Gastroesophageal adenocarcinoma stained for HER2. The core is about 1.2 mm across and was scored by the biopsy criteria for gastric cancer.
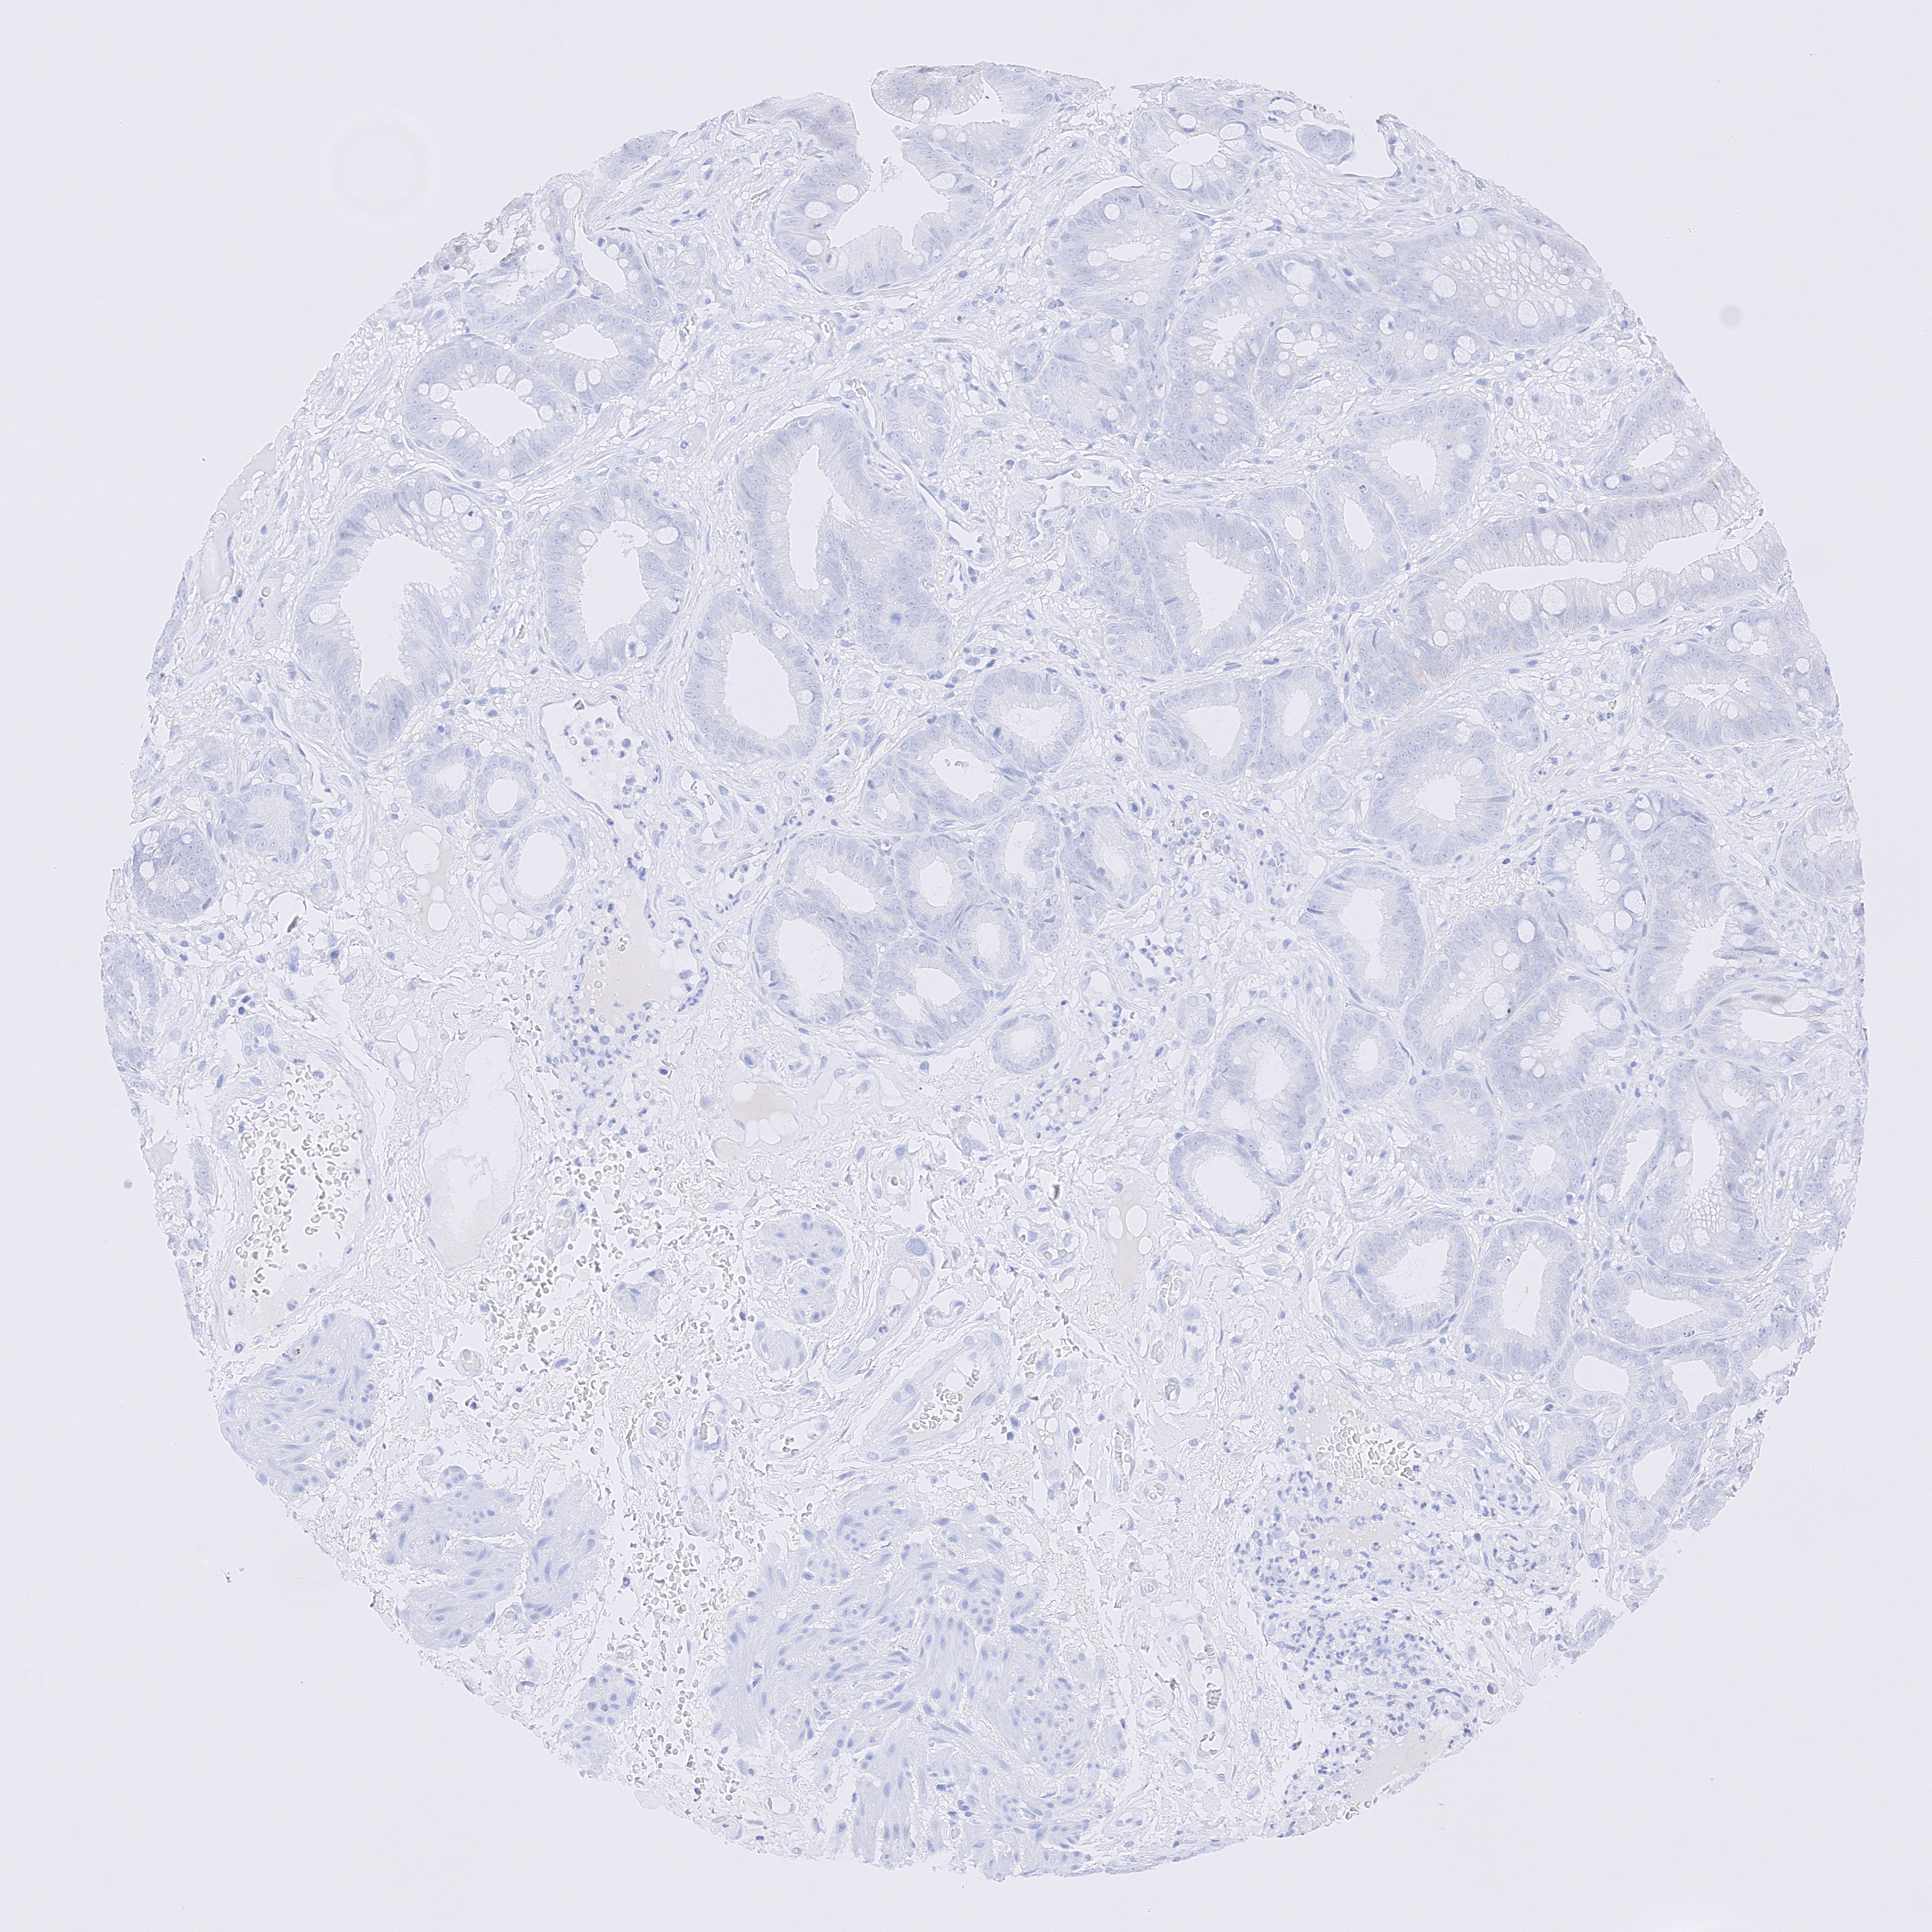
{"her2_ihc_score": "0", "interpretation": "negative"}